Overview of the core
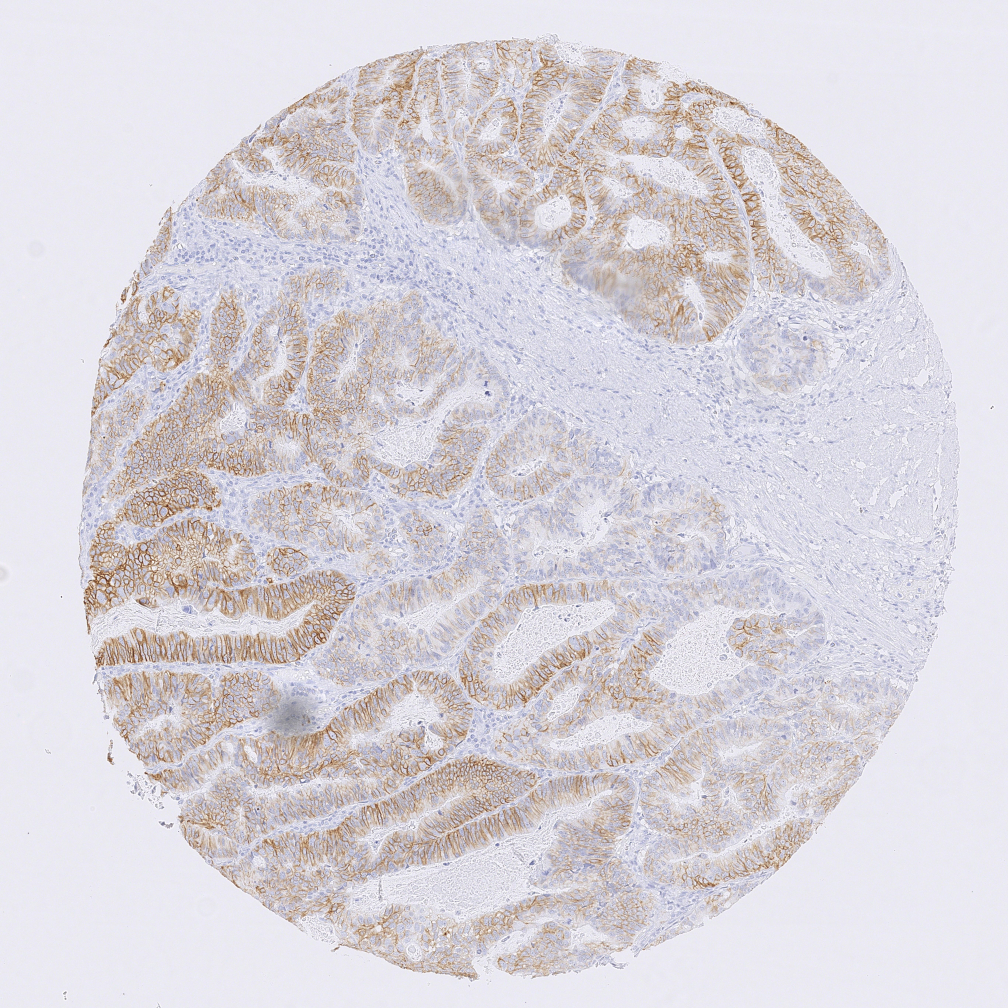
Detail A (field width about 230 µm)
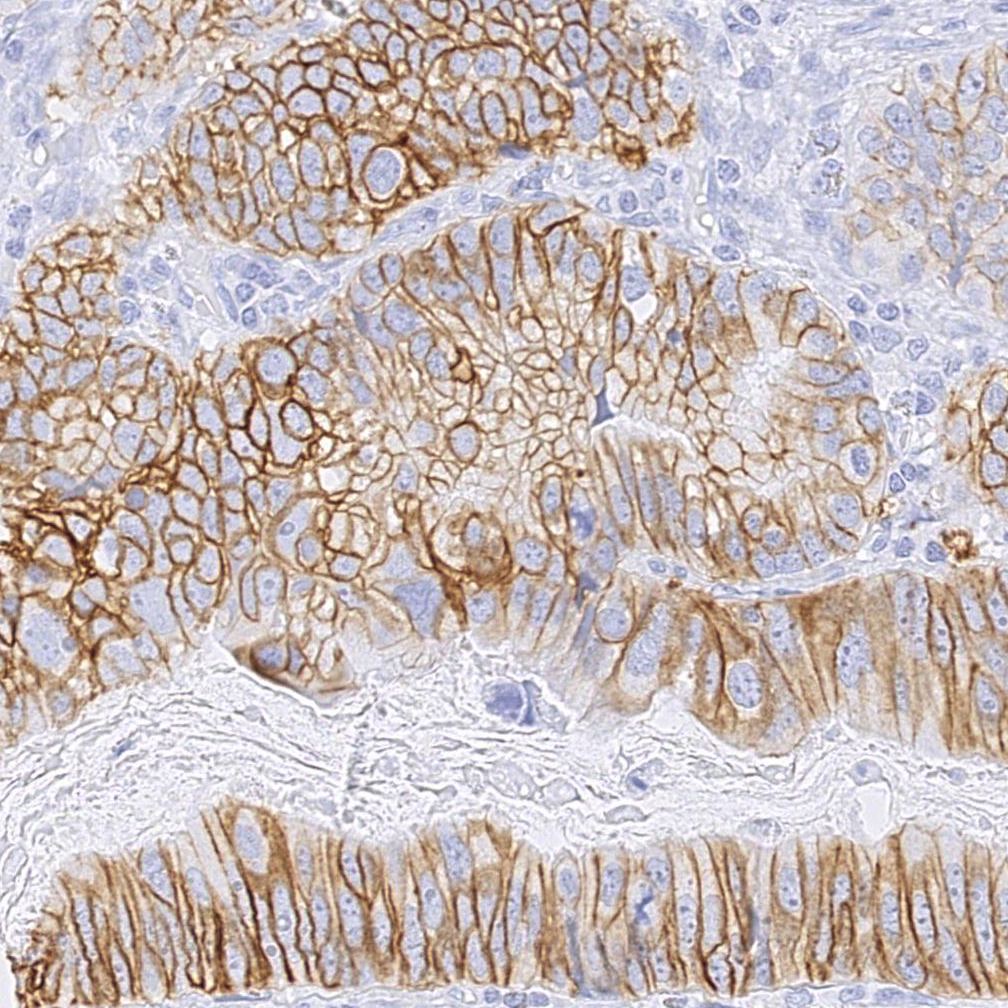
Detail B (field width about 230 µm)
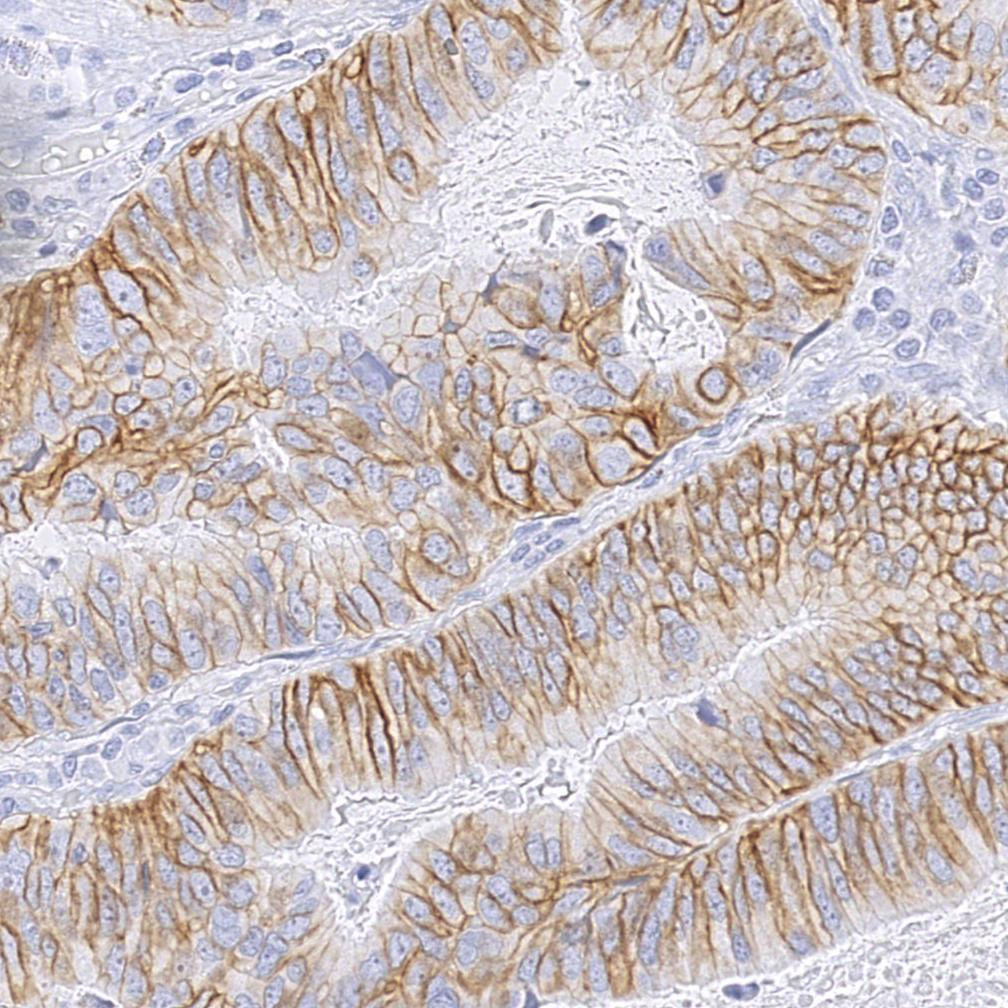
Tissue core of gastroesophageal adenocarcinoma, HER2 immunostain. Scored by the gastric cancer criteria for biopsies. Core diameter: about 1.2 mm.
IHC score: 2+
Interpretation: equivocal. In situ hybridization is needed.
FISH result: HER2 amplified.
IHC 2+ with this result gives a final HER2 status of positive.